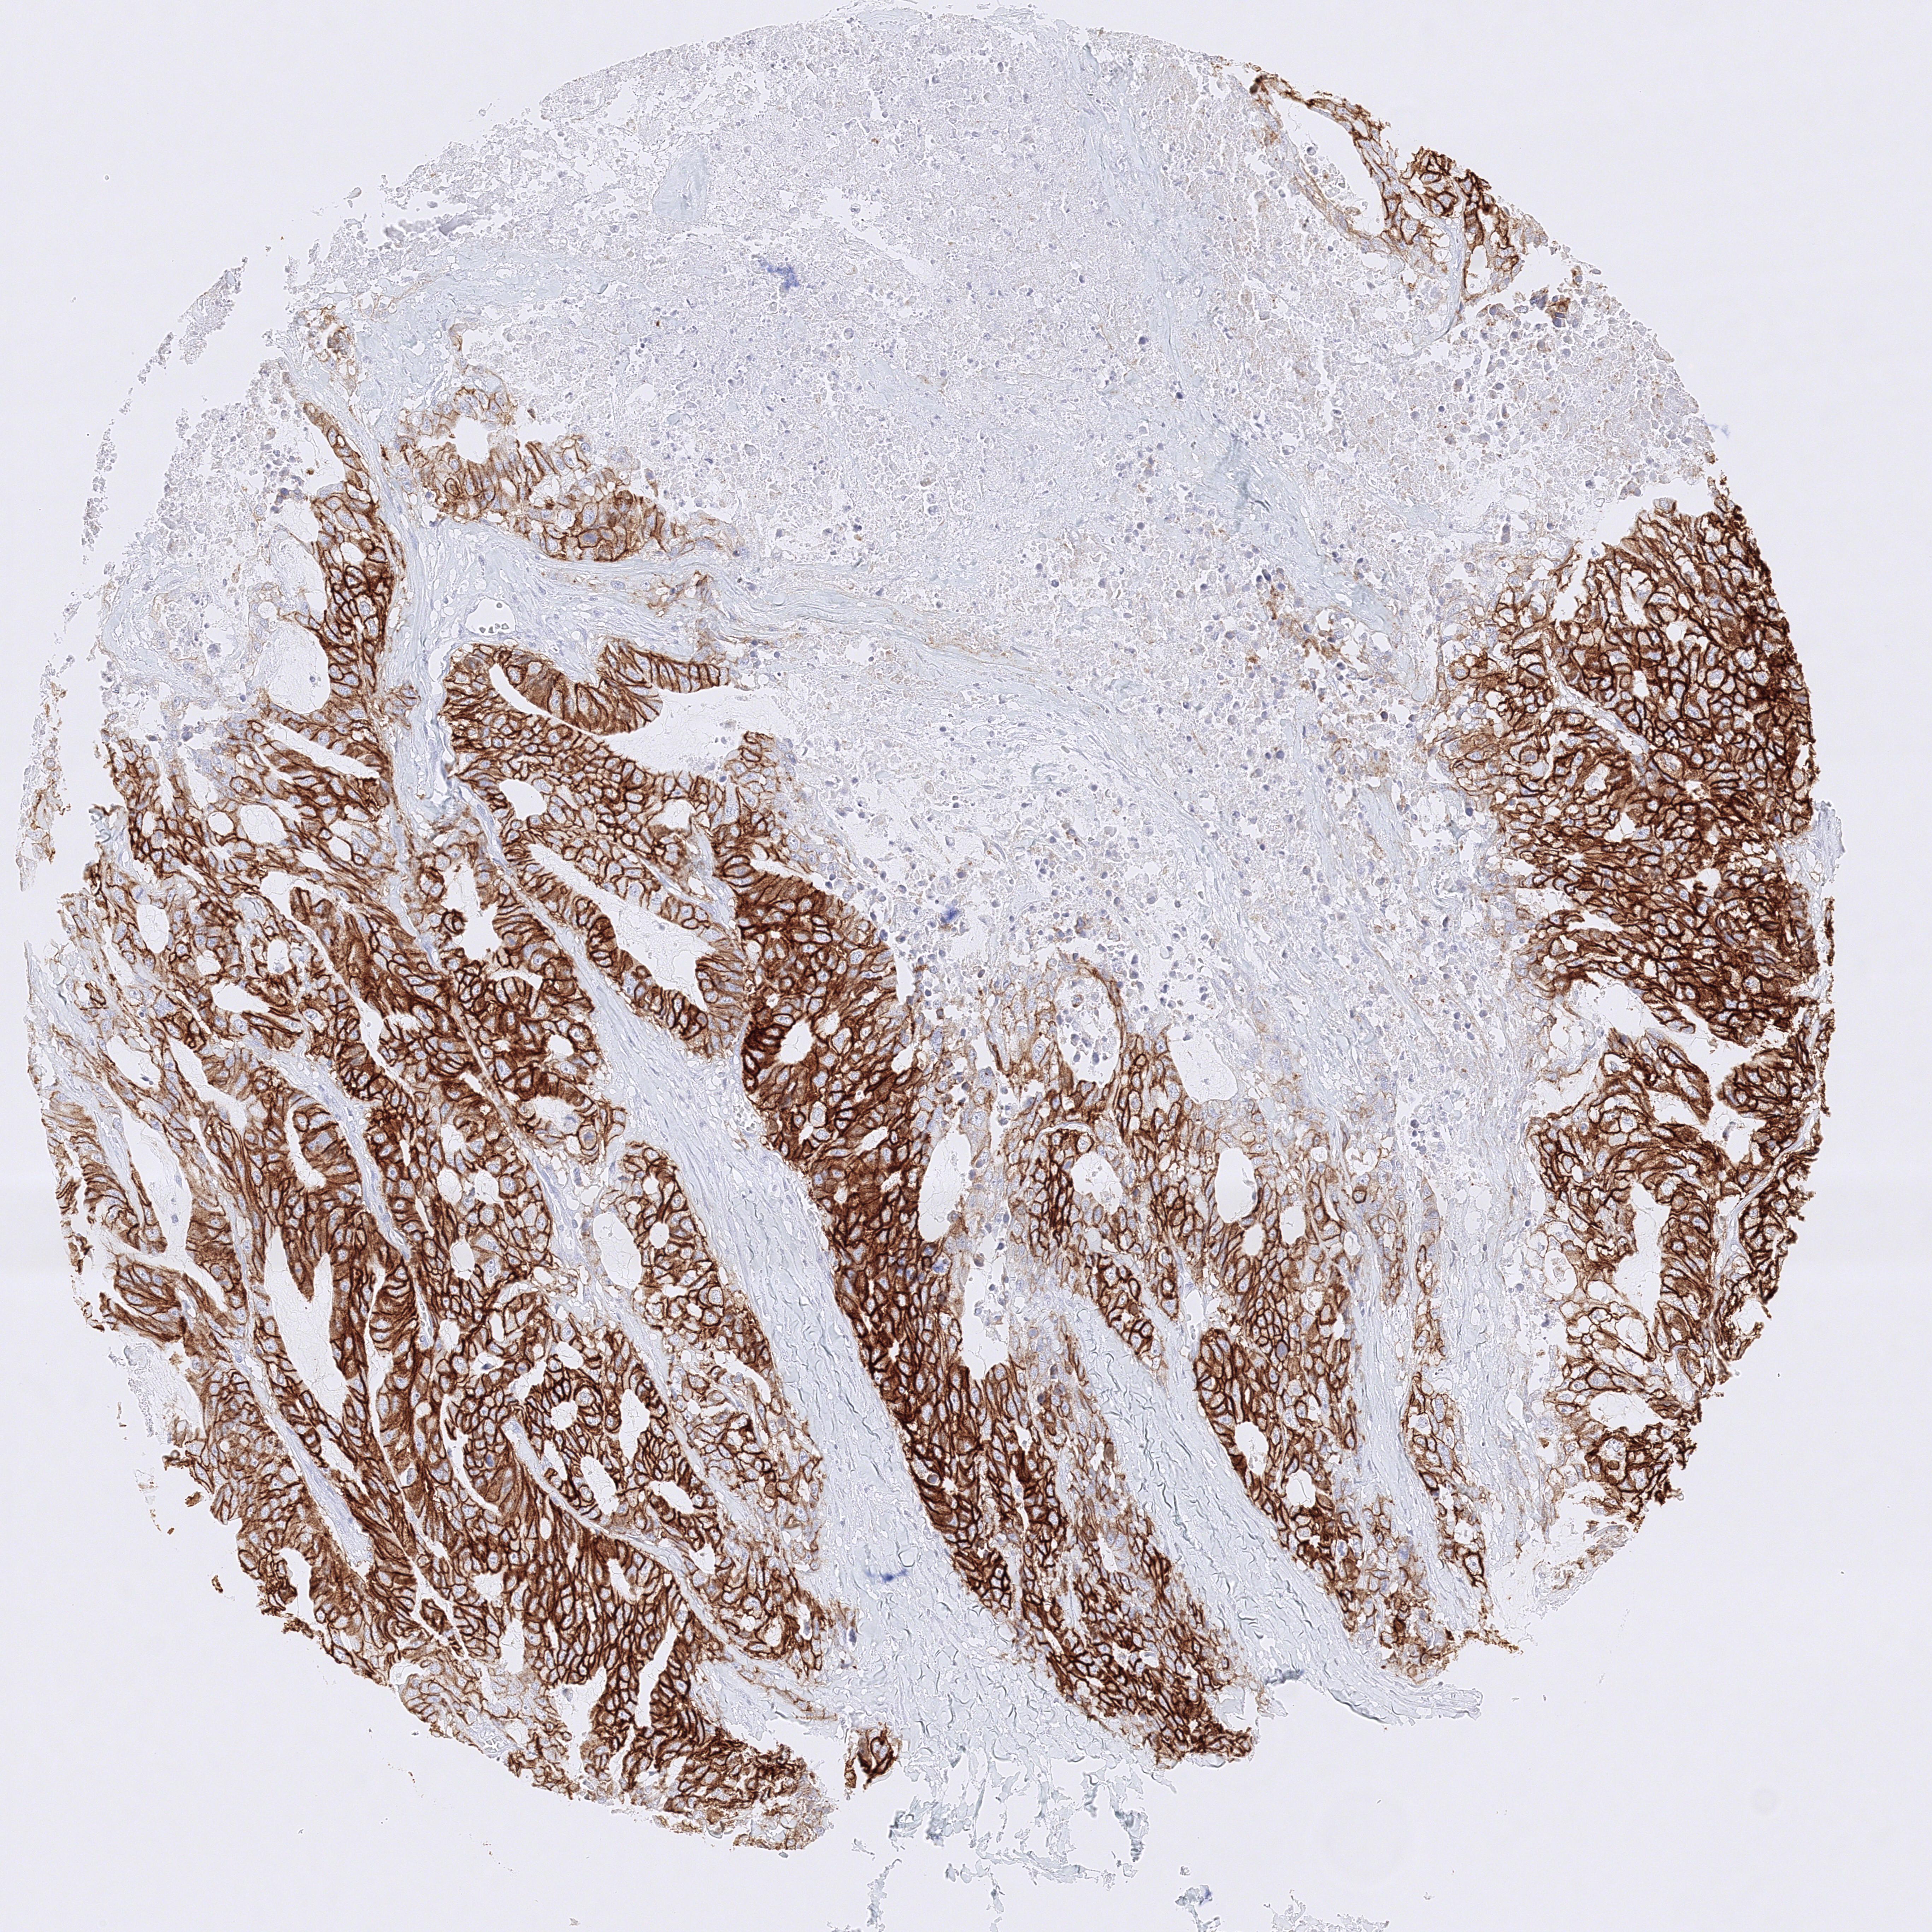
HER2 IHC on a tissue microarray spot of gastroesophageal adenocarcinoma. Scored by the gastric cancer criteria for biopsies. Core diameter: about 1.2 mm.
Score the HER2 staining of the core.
Positive for HER2 by immunohistochemistry (score 3+).